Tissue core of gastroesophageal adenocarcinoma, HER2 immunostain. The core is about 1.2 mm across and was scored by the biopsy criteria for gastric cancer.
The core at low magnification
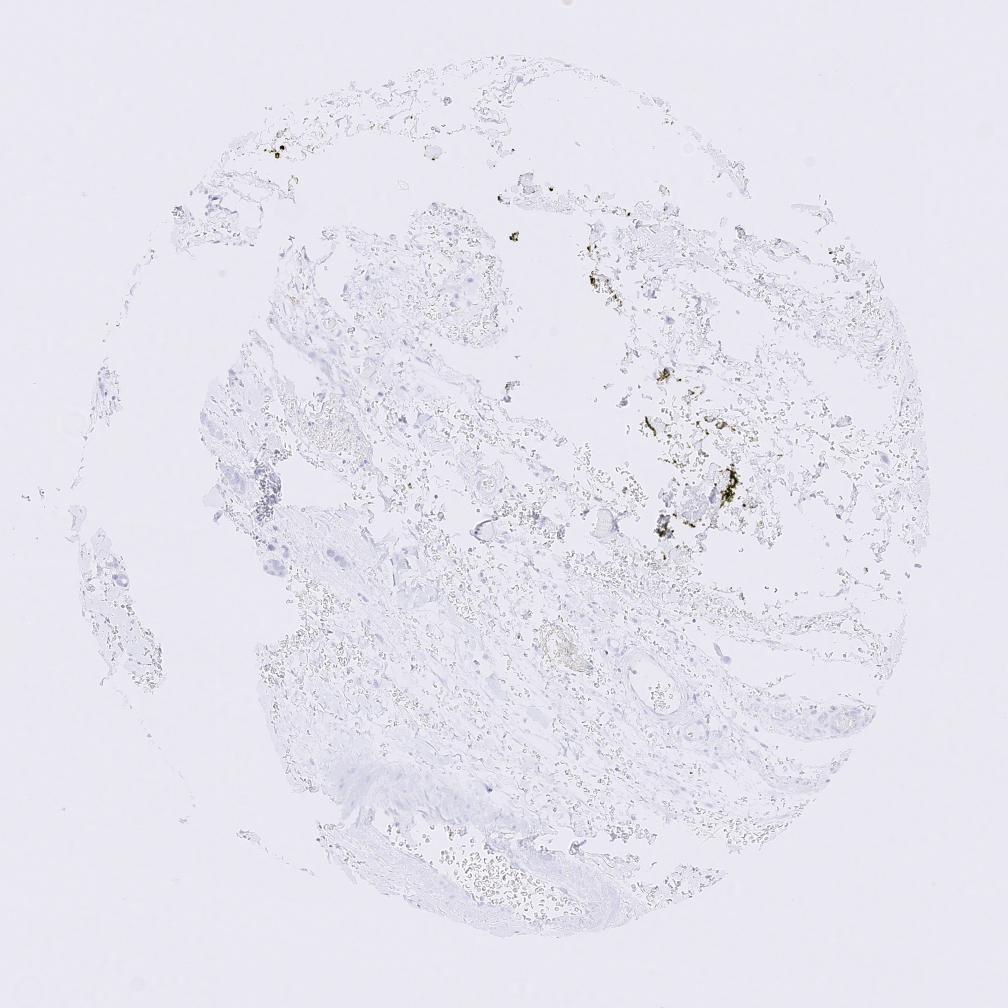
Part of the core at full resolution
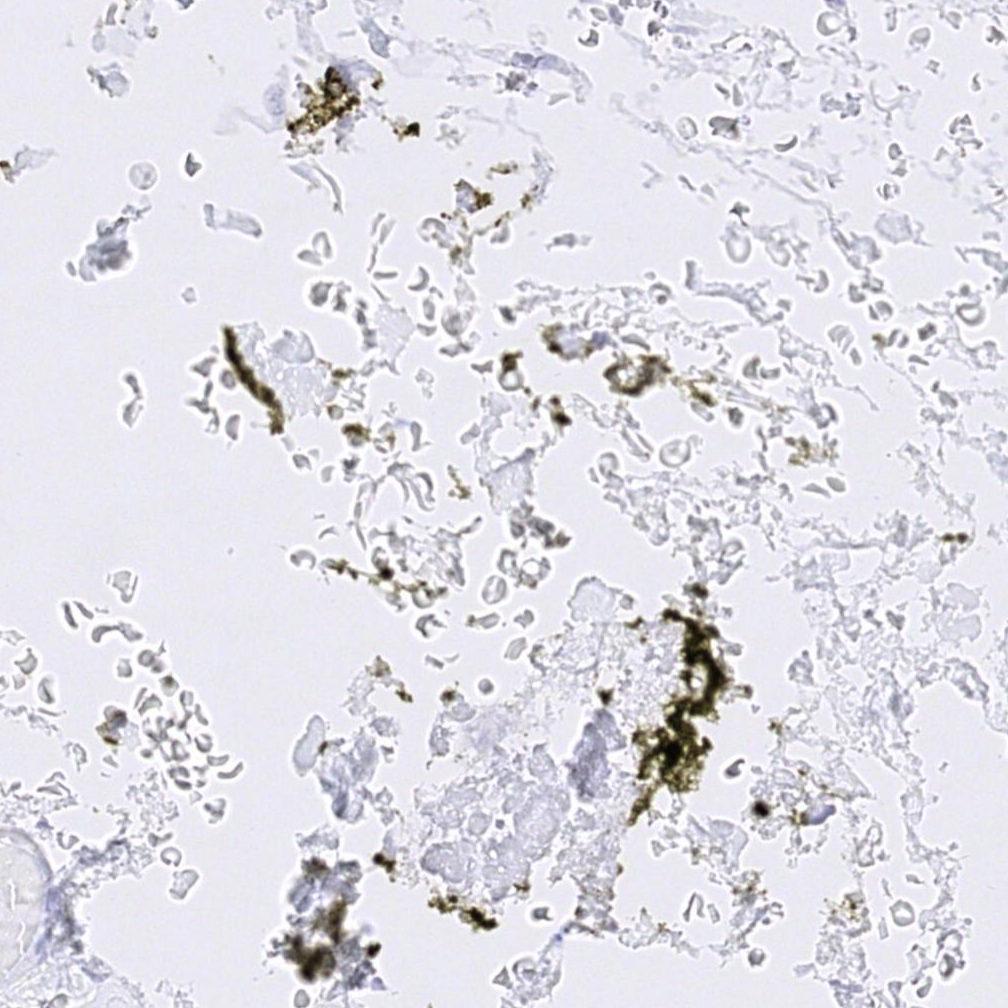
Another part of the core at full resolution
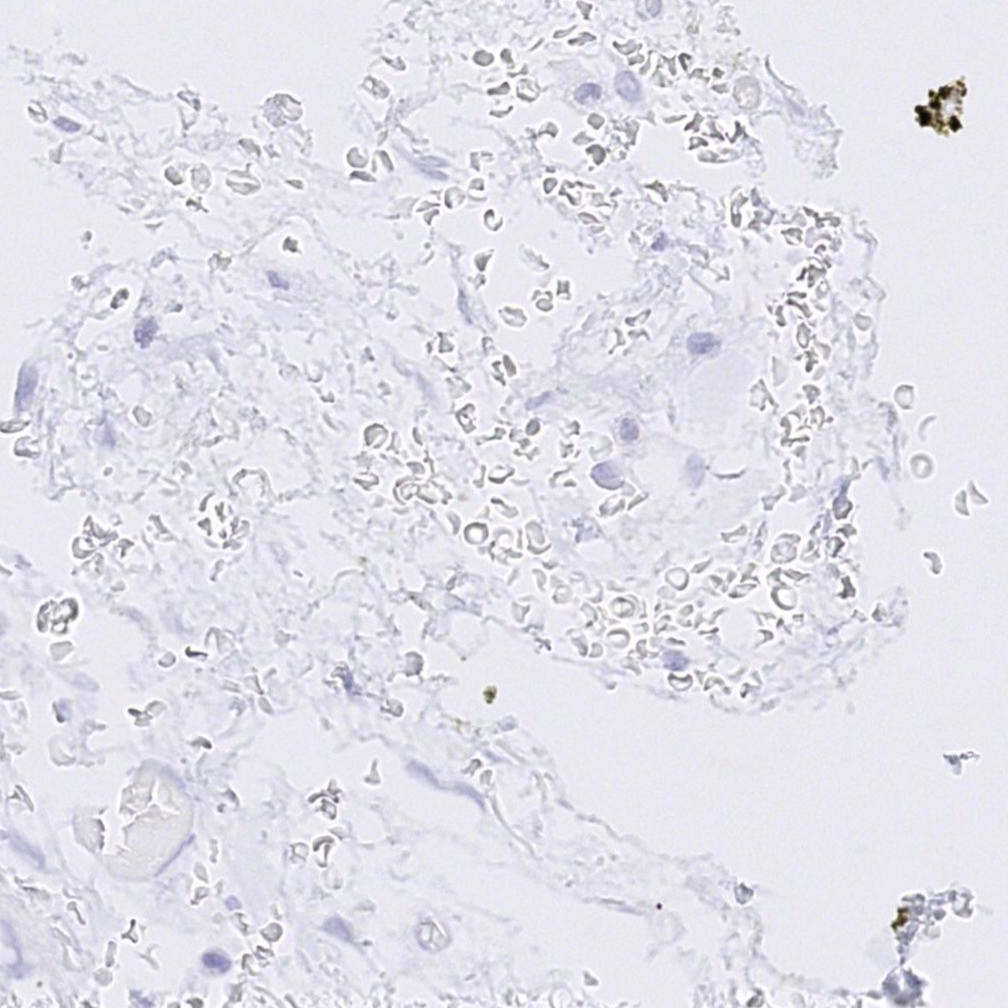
IHC score: 0
Interpretation: negative